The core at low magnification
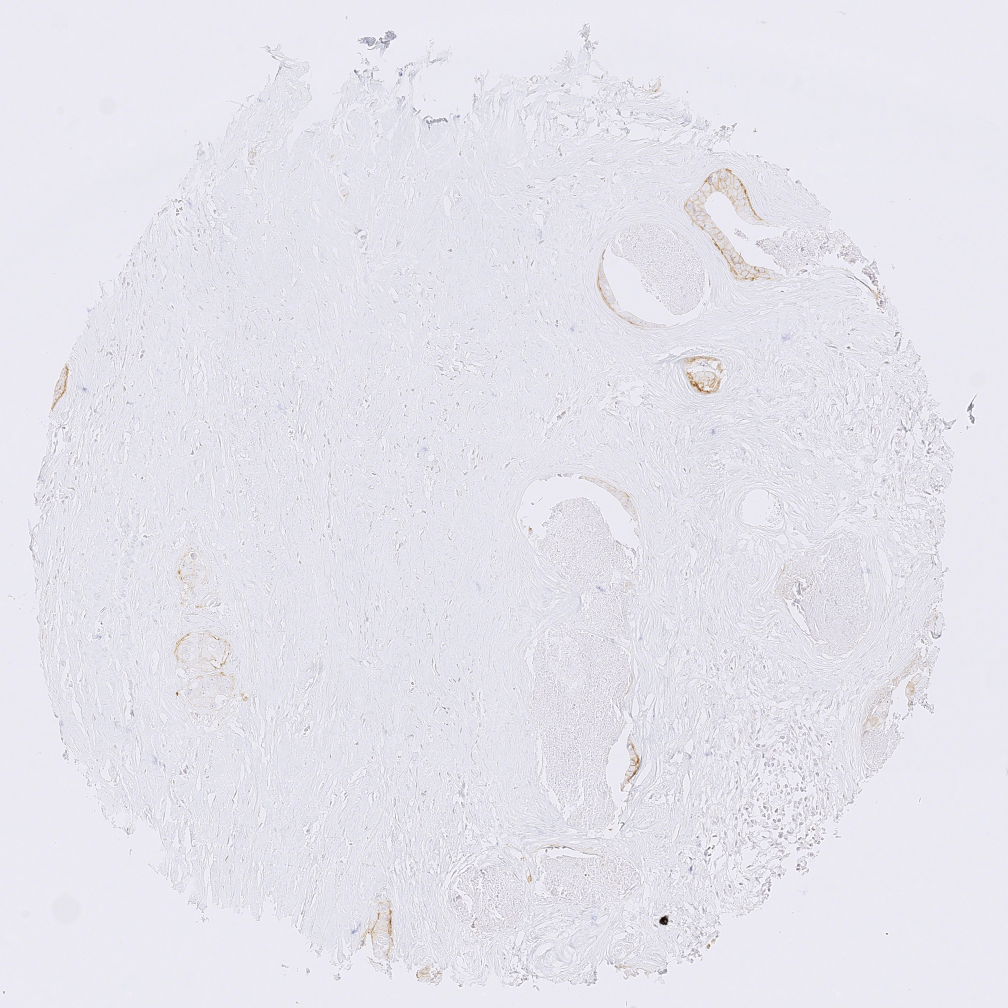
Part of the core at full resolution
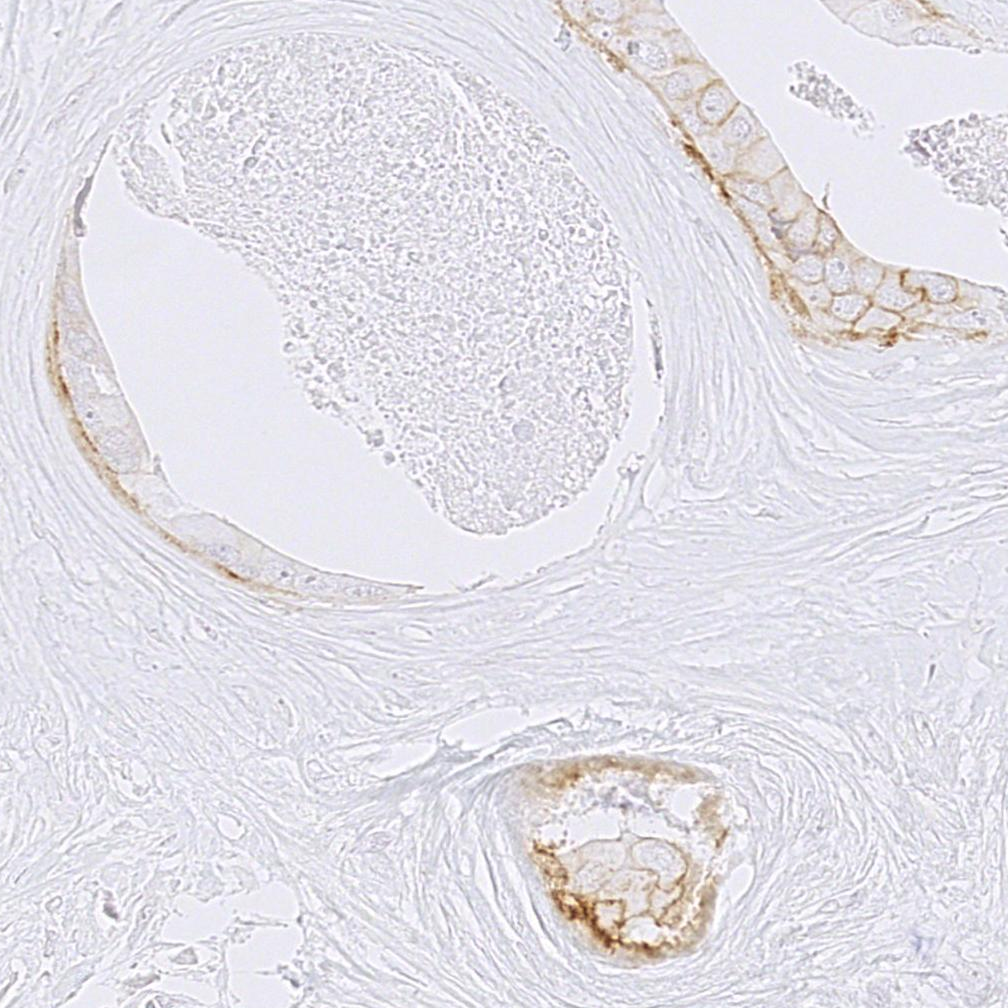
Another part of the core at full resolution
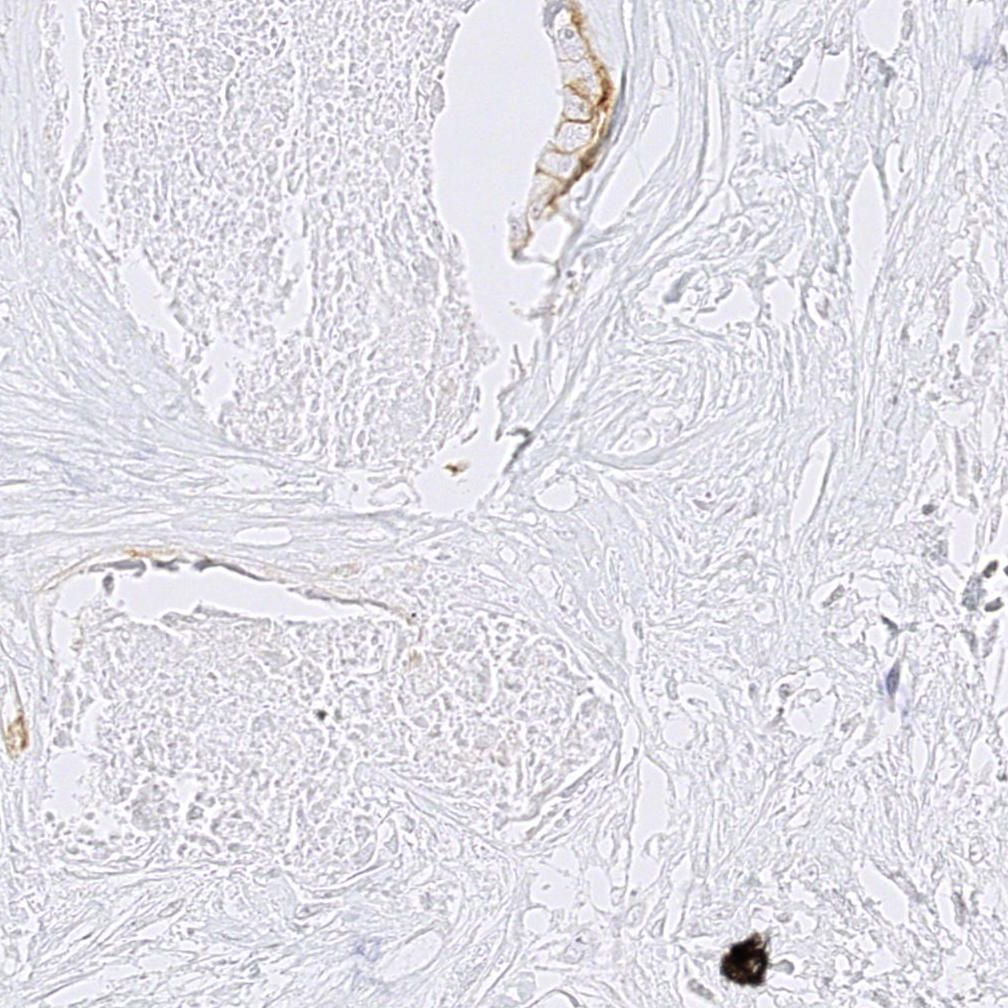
HER2 IHC on a tissue microarray spot of gastroesophageal adenocarcinoma.
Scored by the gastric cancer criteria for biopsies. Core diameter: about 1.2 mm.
{"her2_score": "2+", "interpretation": "equivocal"}
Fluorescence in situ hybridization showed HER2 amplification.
Final HER2 status: positive.